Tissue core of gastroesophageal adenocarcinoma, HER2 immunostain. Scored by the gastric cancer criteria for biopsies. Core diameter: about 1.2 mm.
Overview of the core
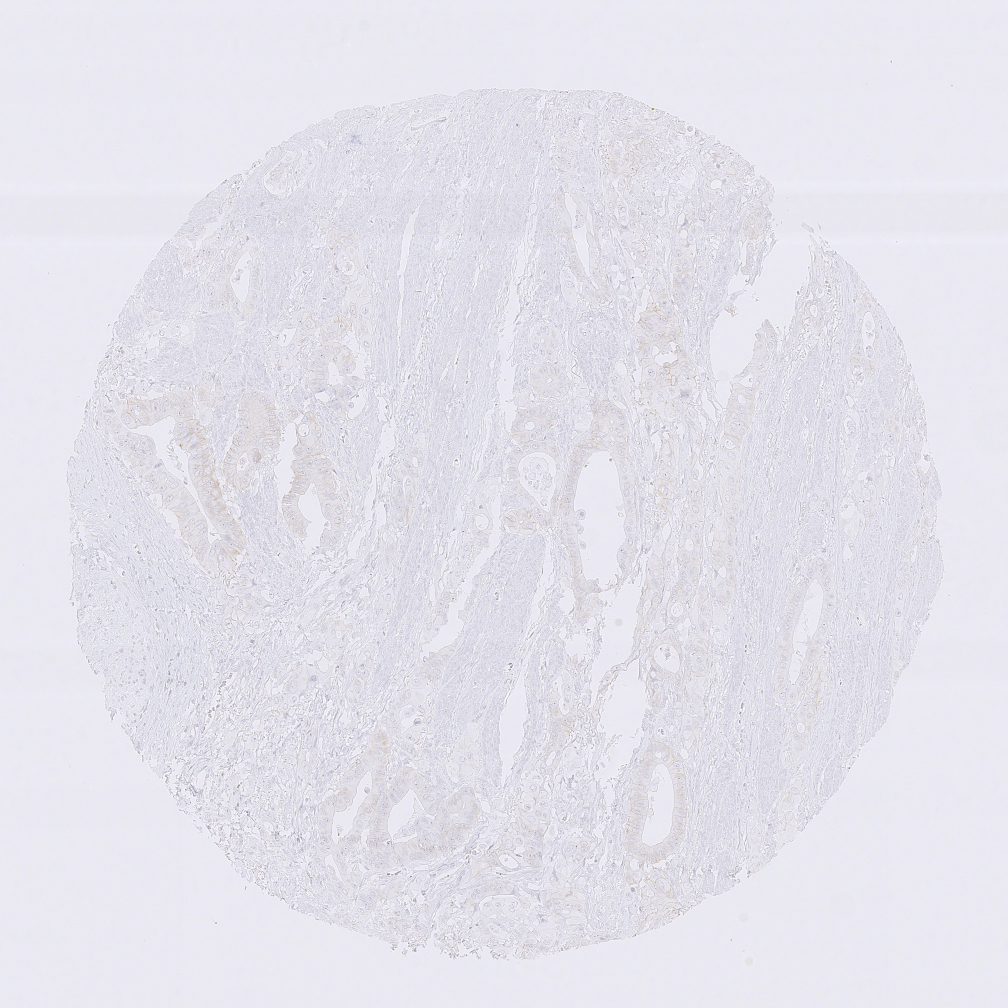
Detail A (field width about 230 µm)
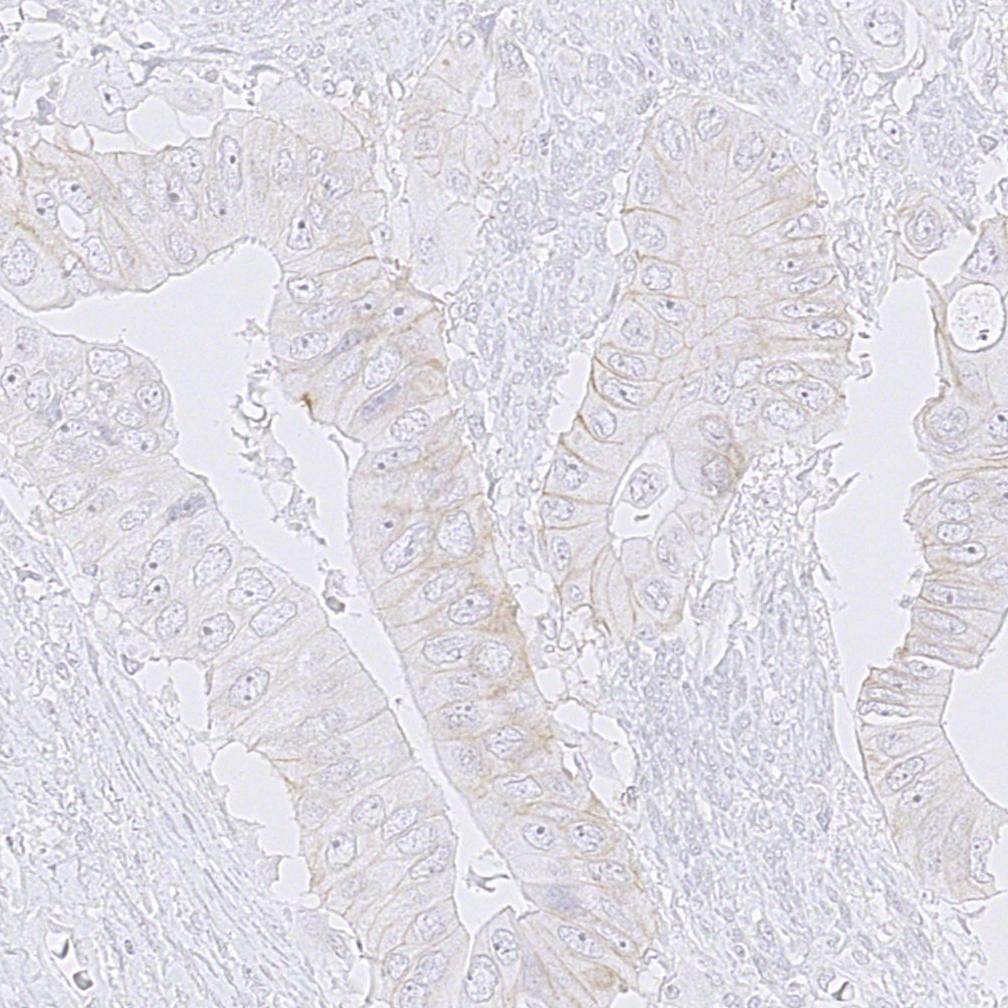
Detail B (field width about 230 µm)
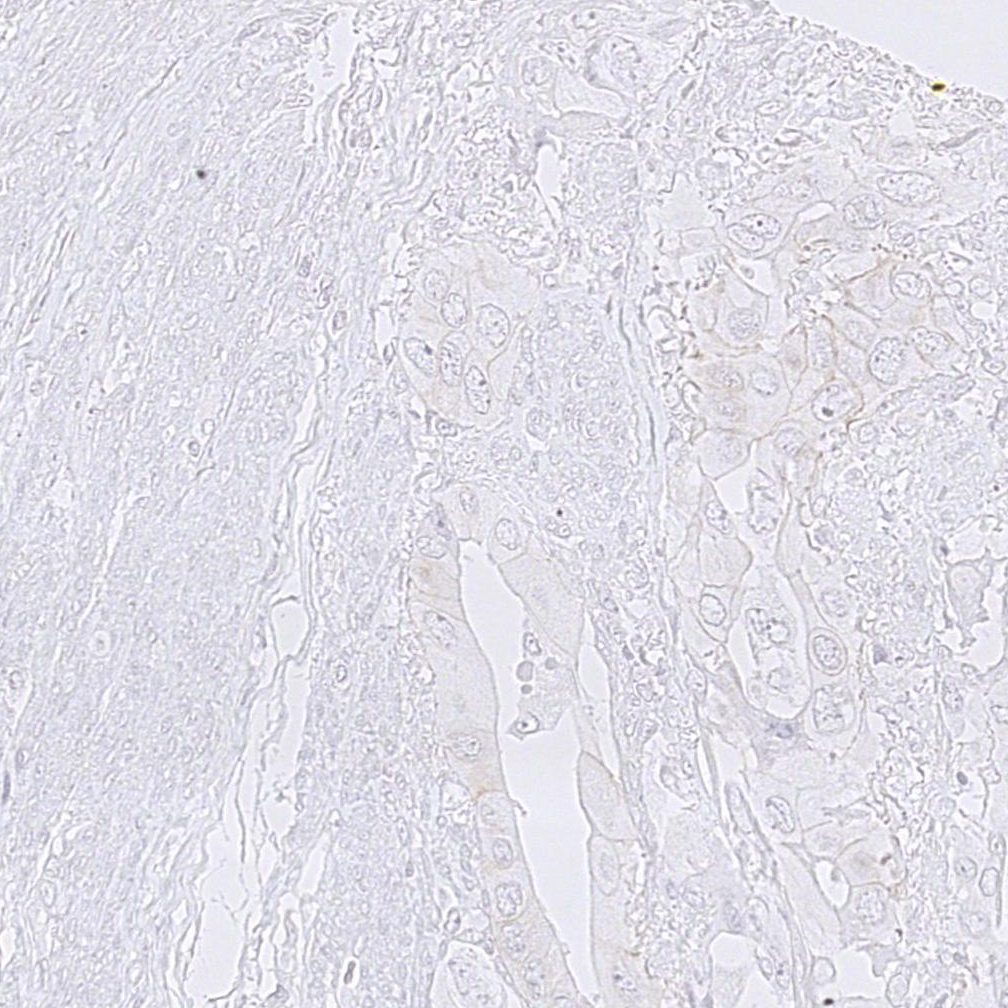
Score 0, which is negative.